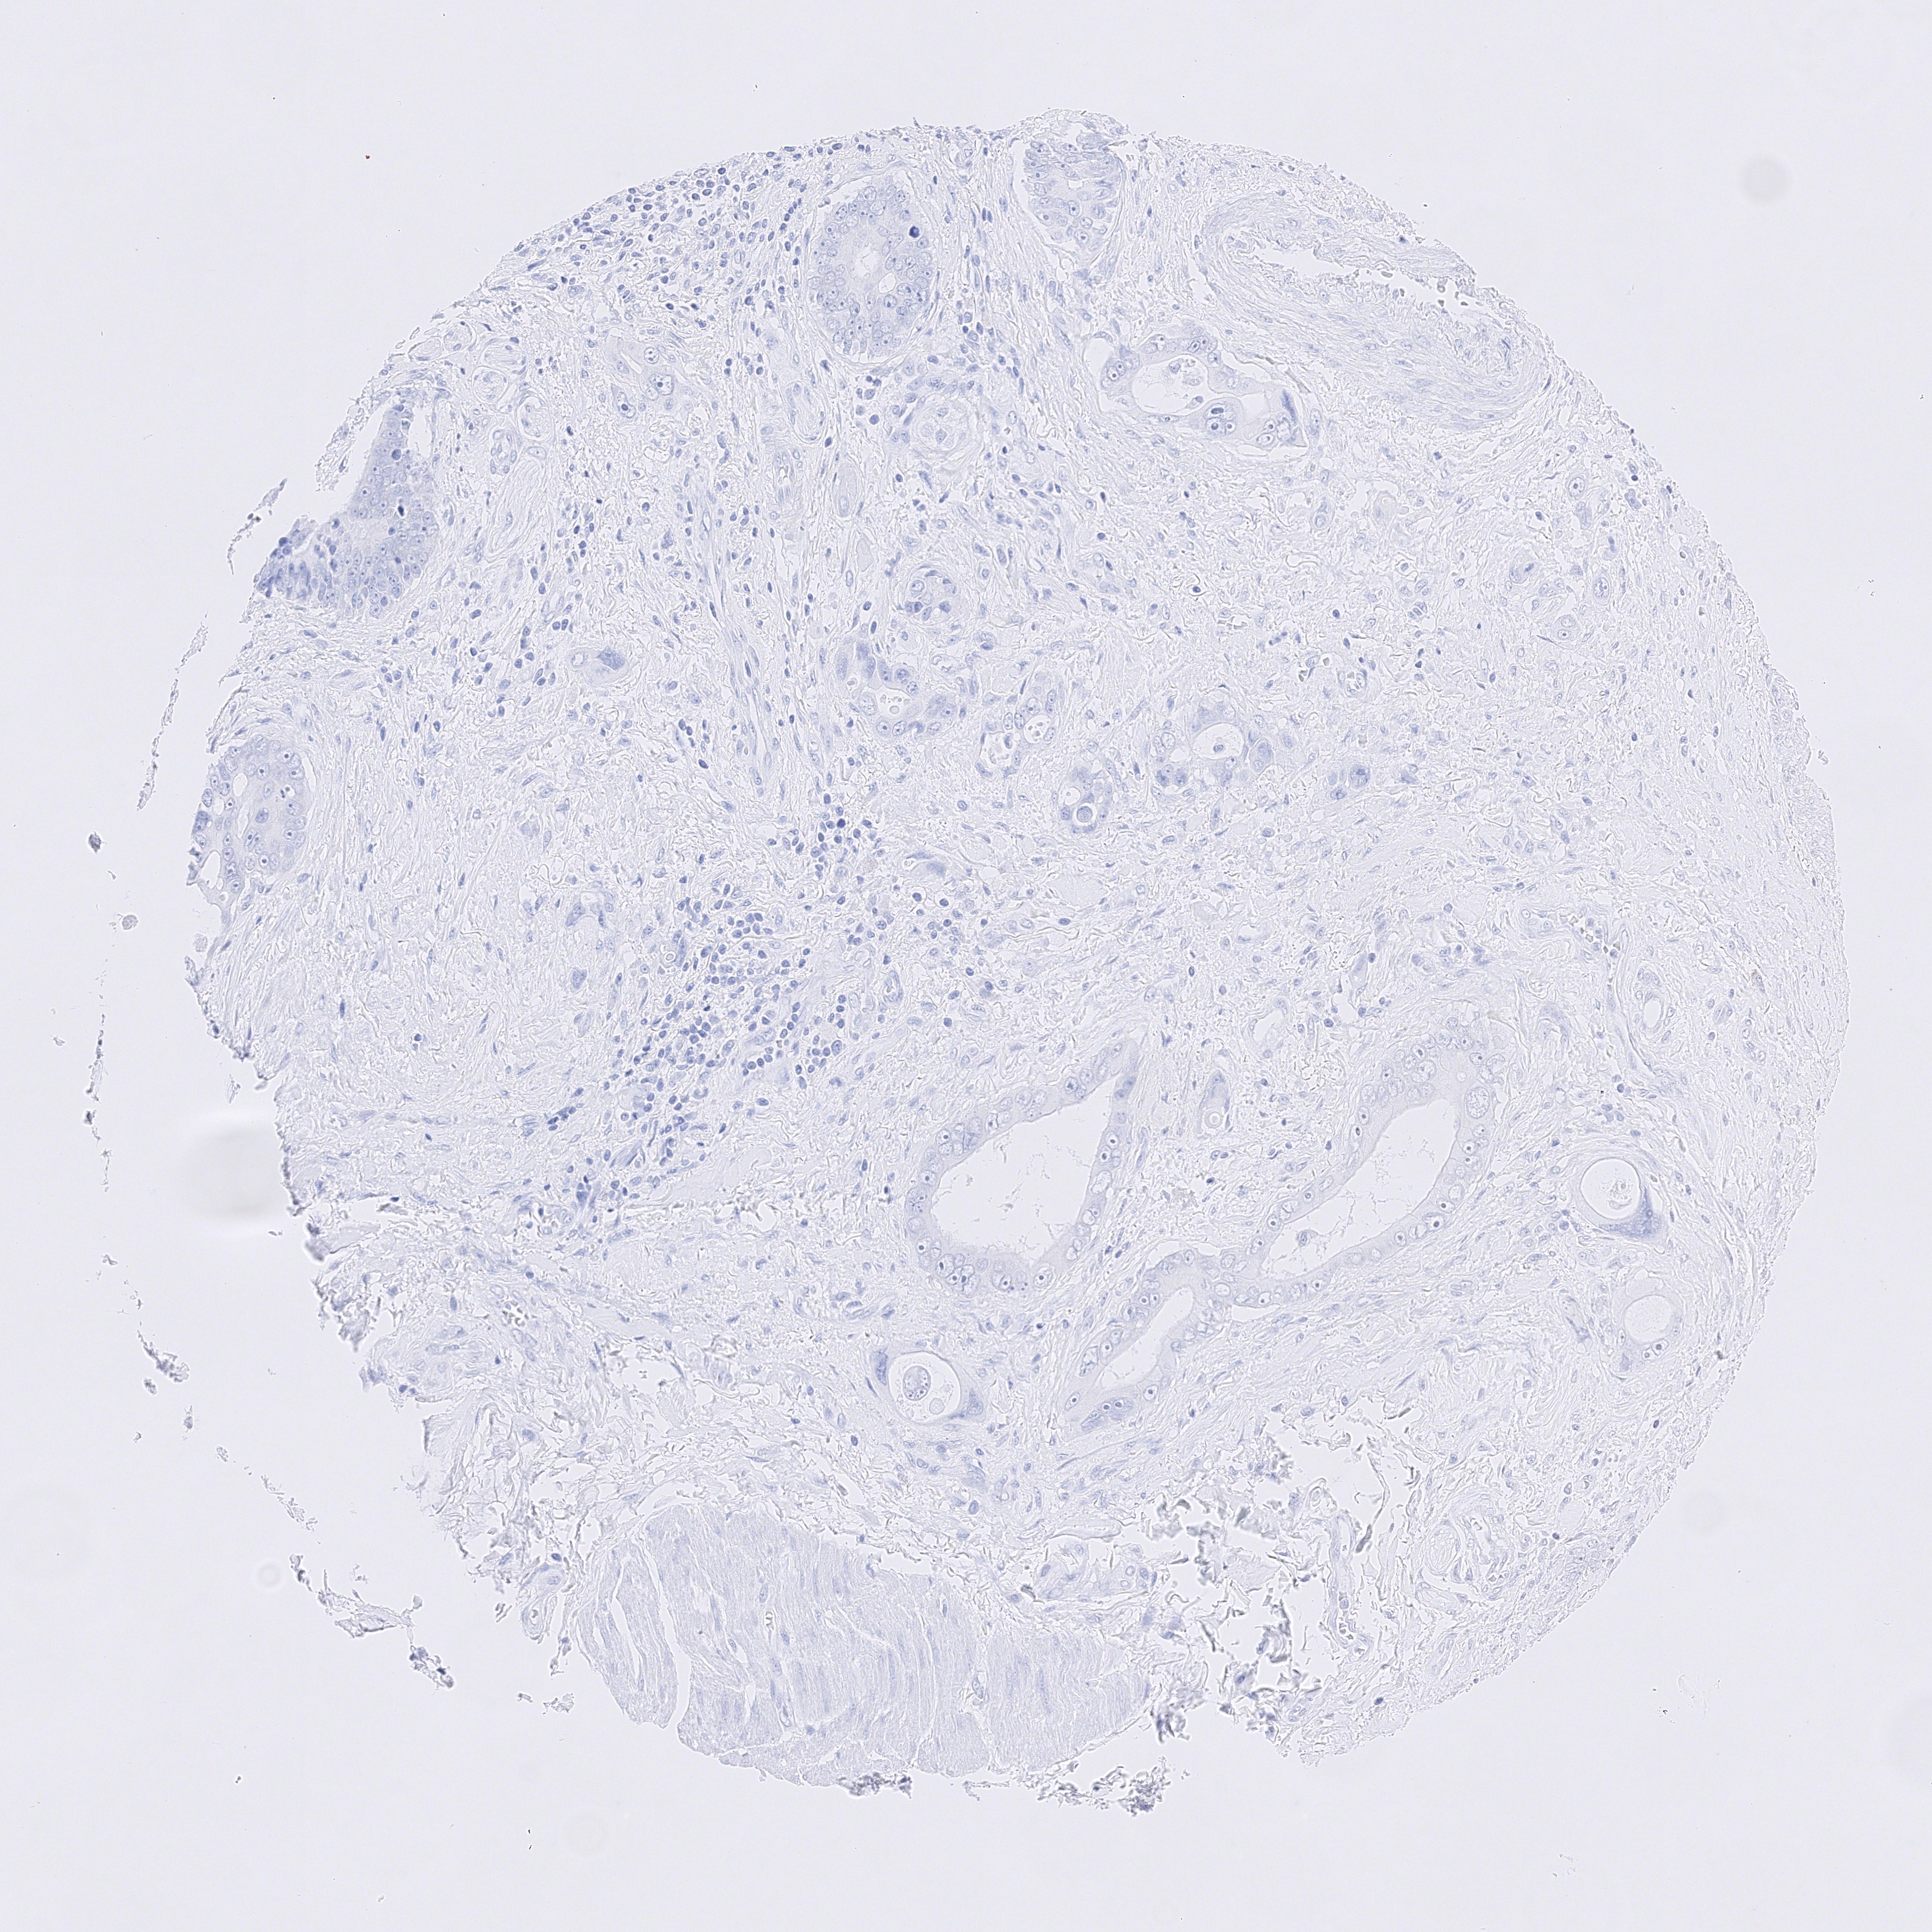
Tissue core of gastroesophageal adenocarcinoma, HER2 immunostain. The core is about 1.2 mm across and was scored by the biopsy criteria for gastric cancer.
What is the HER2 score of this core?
IHC score: 0, negative. This score means no membrane staining, or staining in fewer than 5 tumor cells.